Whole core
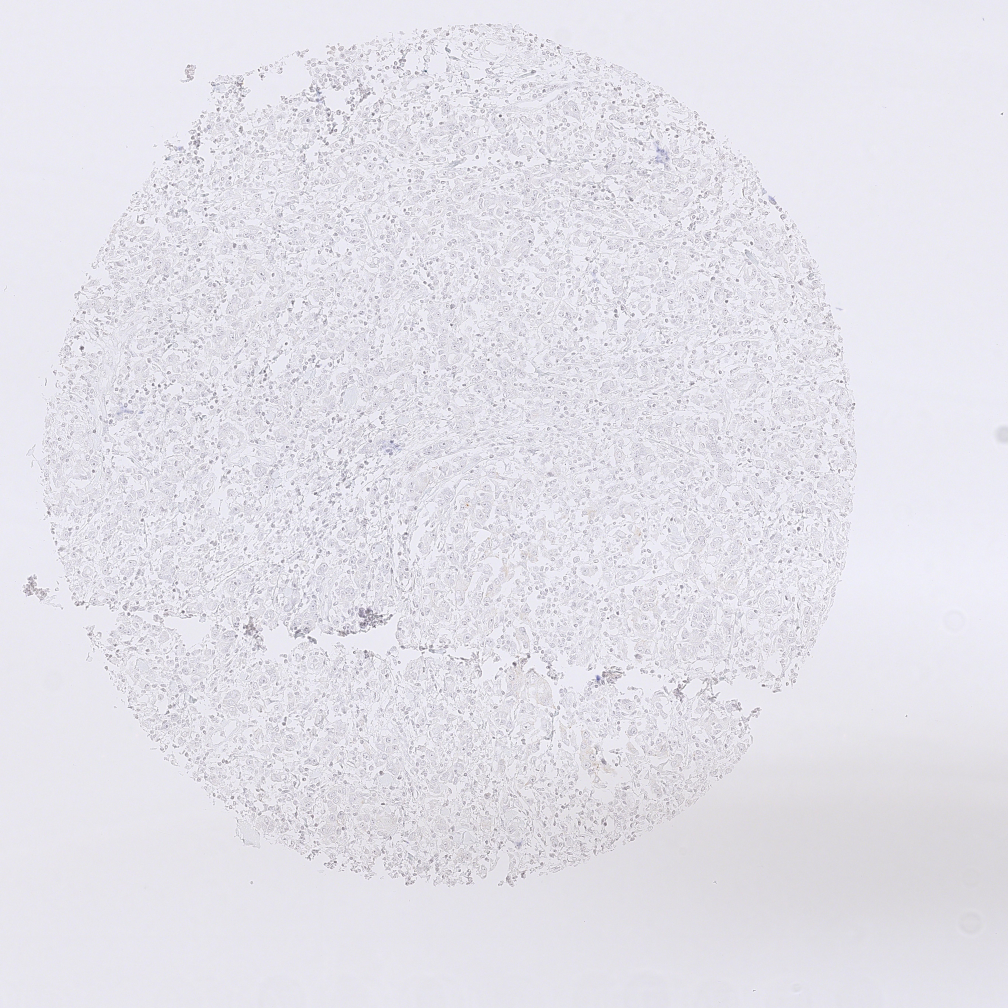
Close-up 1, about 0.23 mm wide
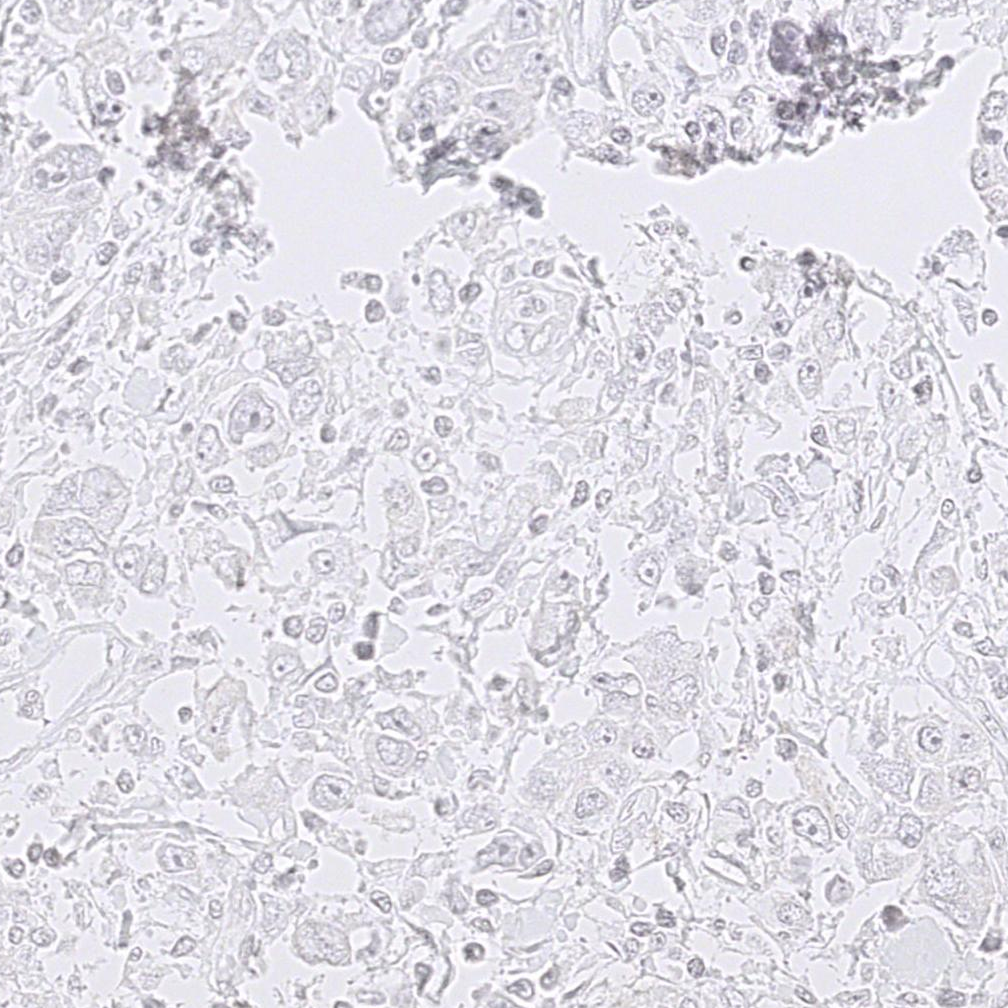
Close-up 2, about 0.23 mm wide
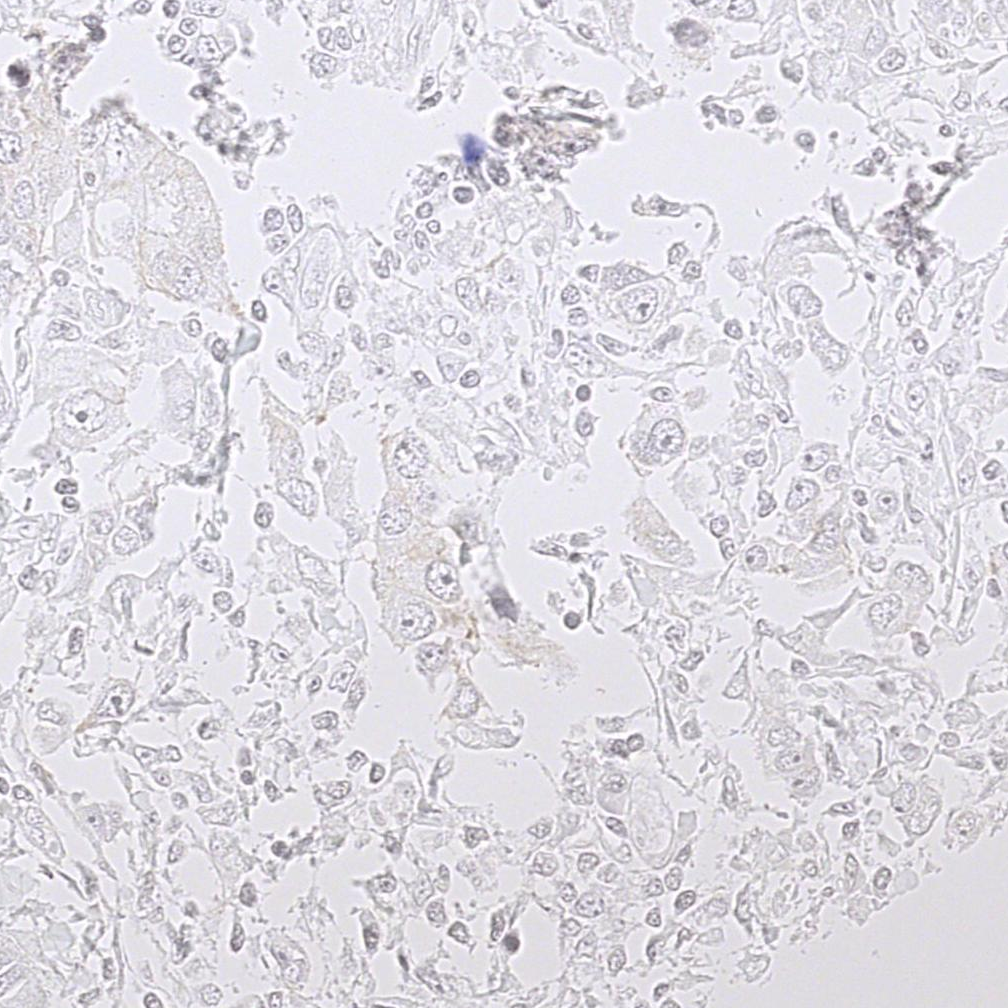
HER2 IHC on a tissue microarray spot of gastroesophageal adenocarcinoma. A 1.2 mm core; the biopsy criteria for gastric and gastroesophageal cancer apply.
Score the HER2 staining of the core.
Negative for HER2 by immunohistochemistry (score 0).